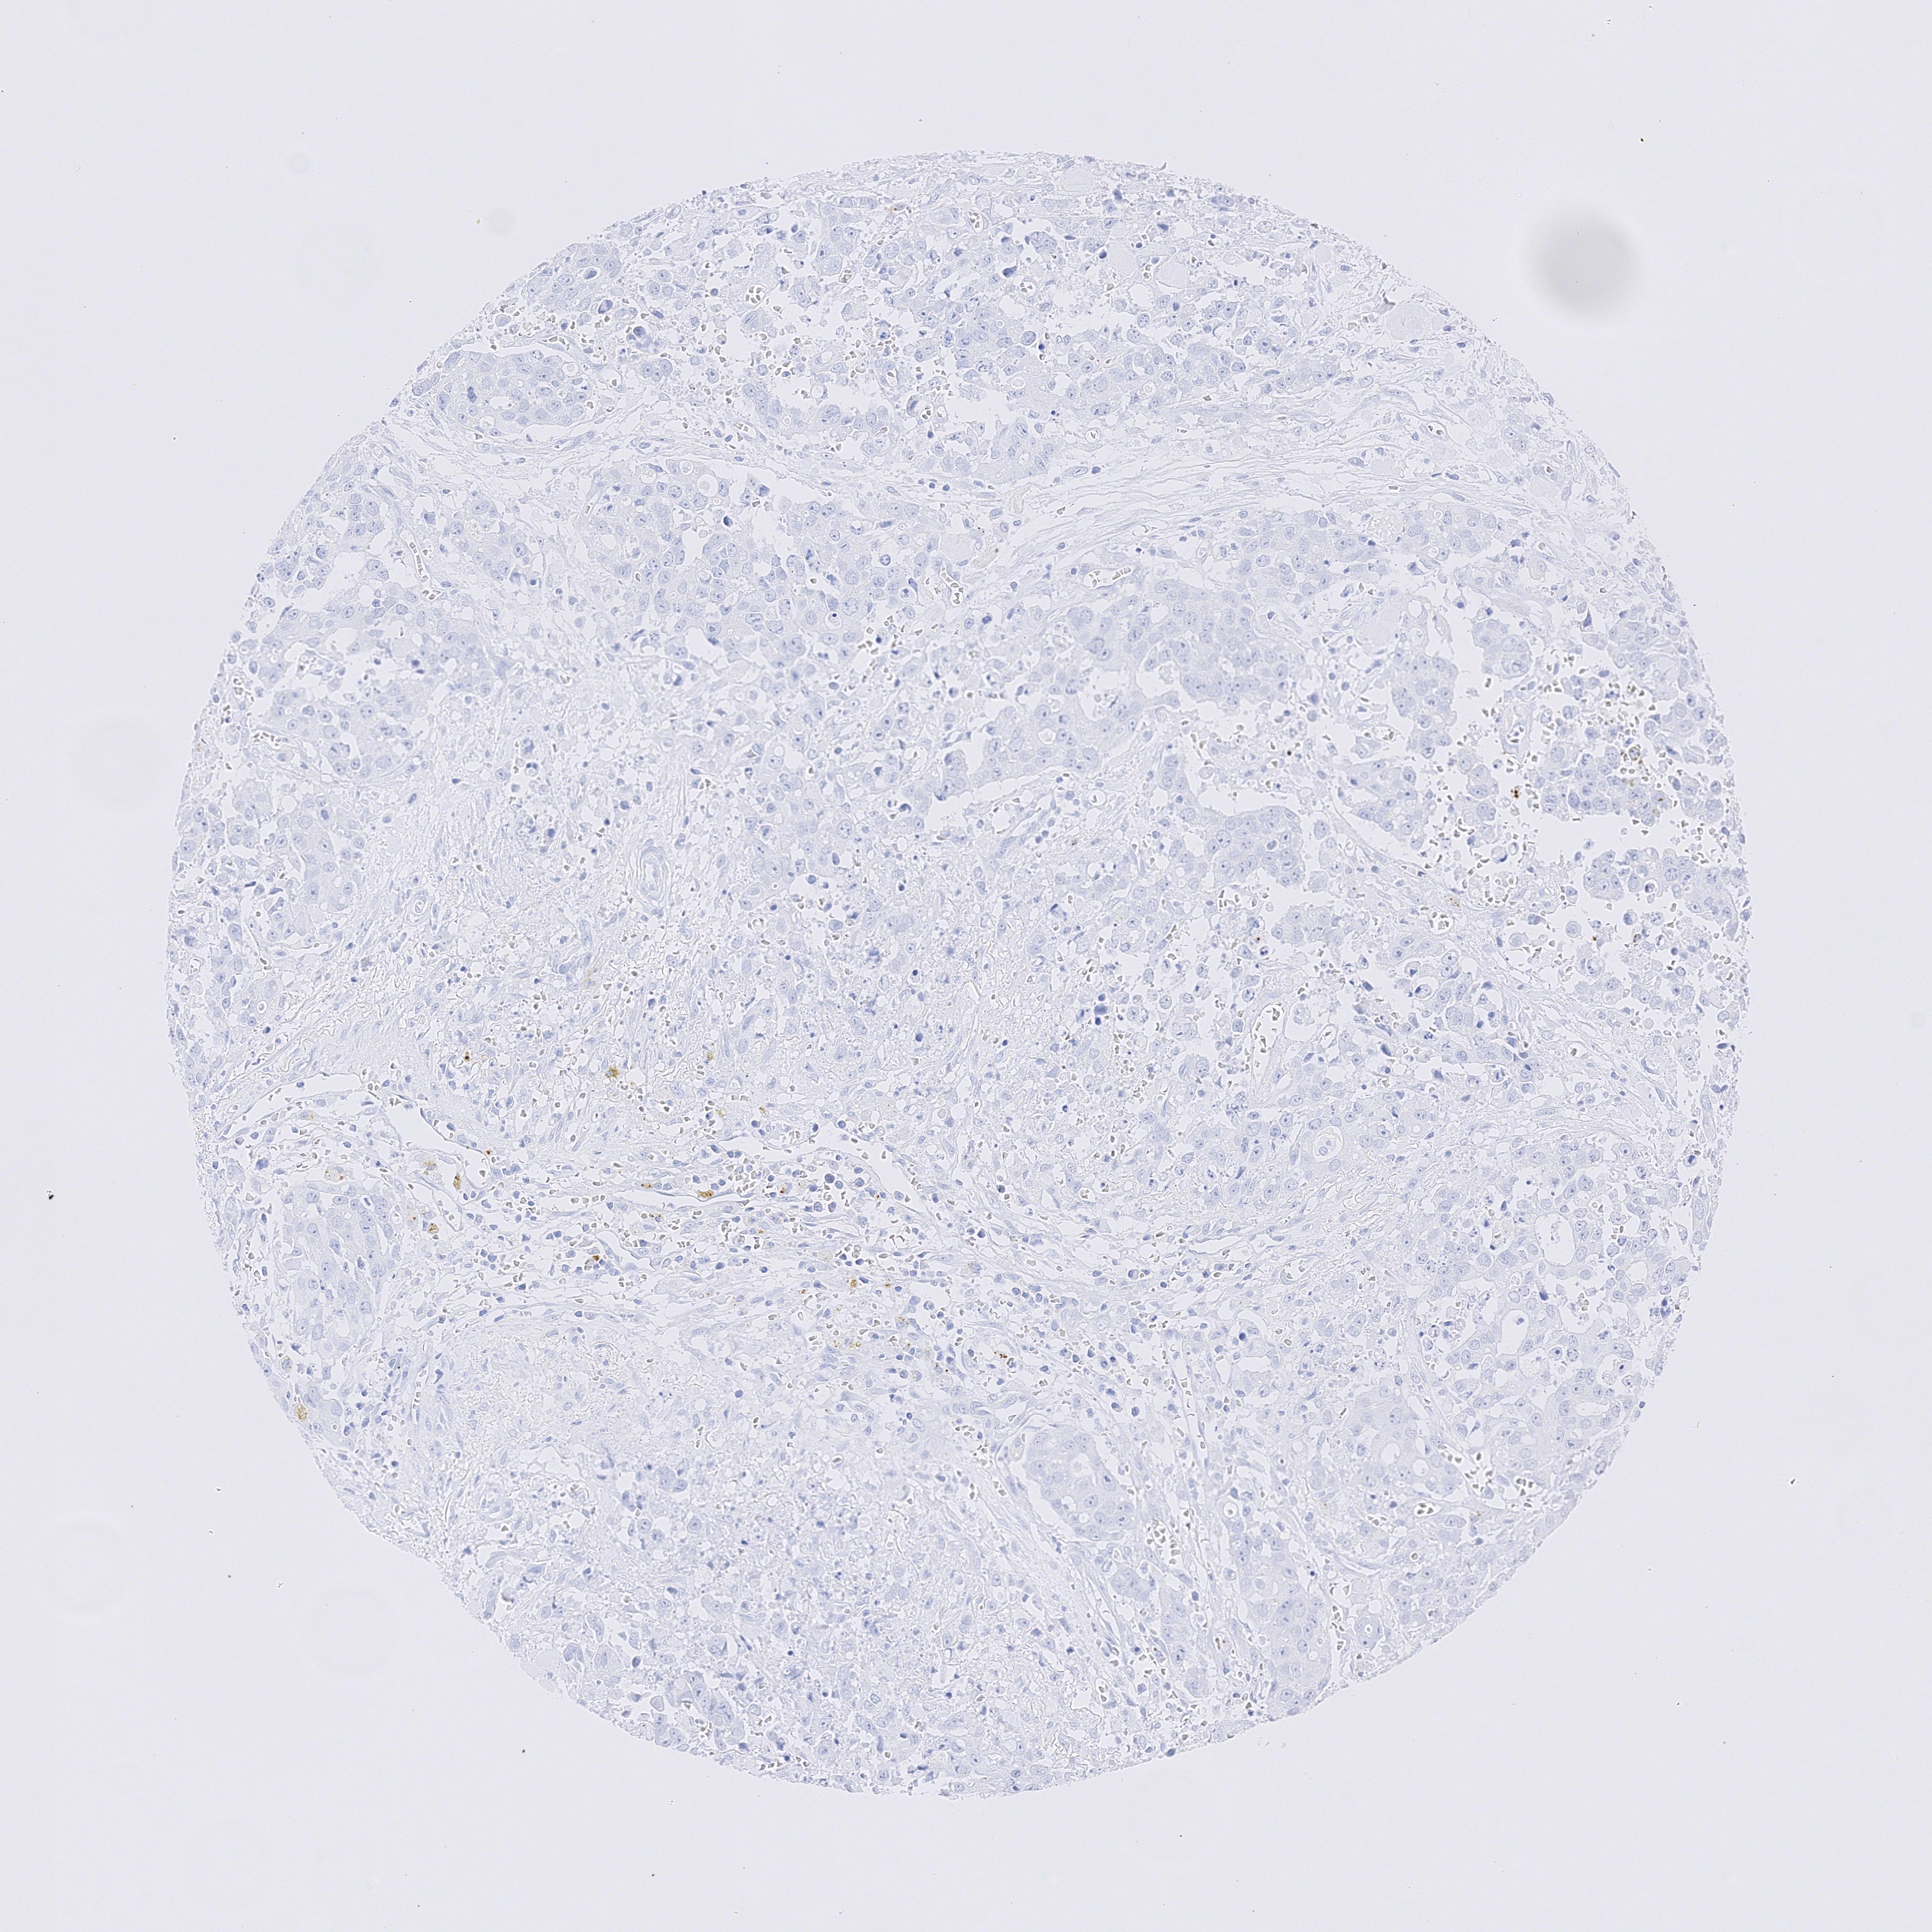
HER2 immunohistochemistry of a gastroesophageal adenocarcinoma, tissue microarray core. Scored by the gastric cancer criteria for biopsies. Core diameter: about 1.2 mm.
Negative for HER2 by immunohistochemistry (score 0).